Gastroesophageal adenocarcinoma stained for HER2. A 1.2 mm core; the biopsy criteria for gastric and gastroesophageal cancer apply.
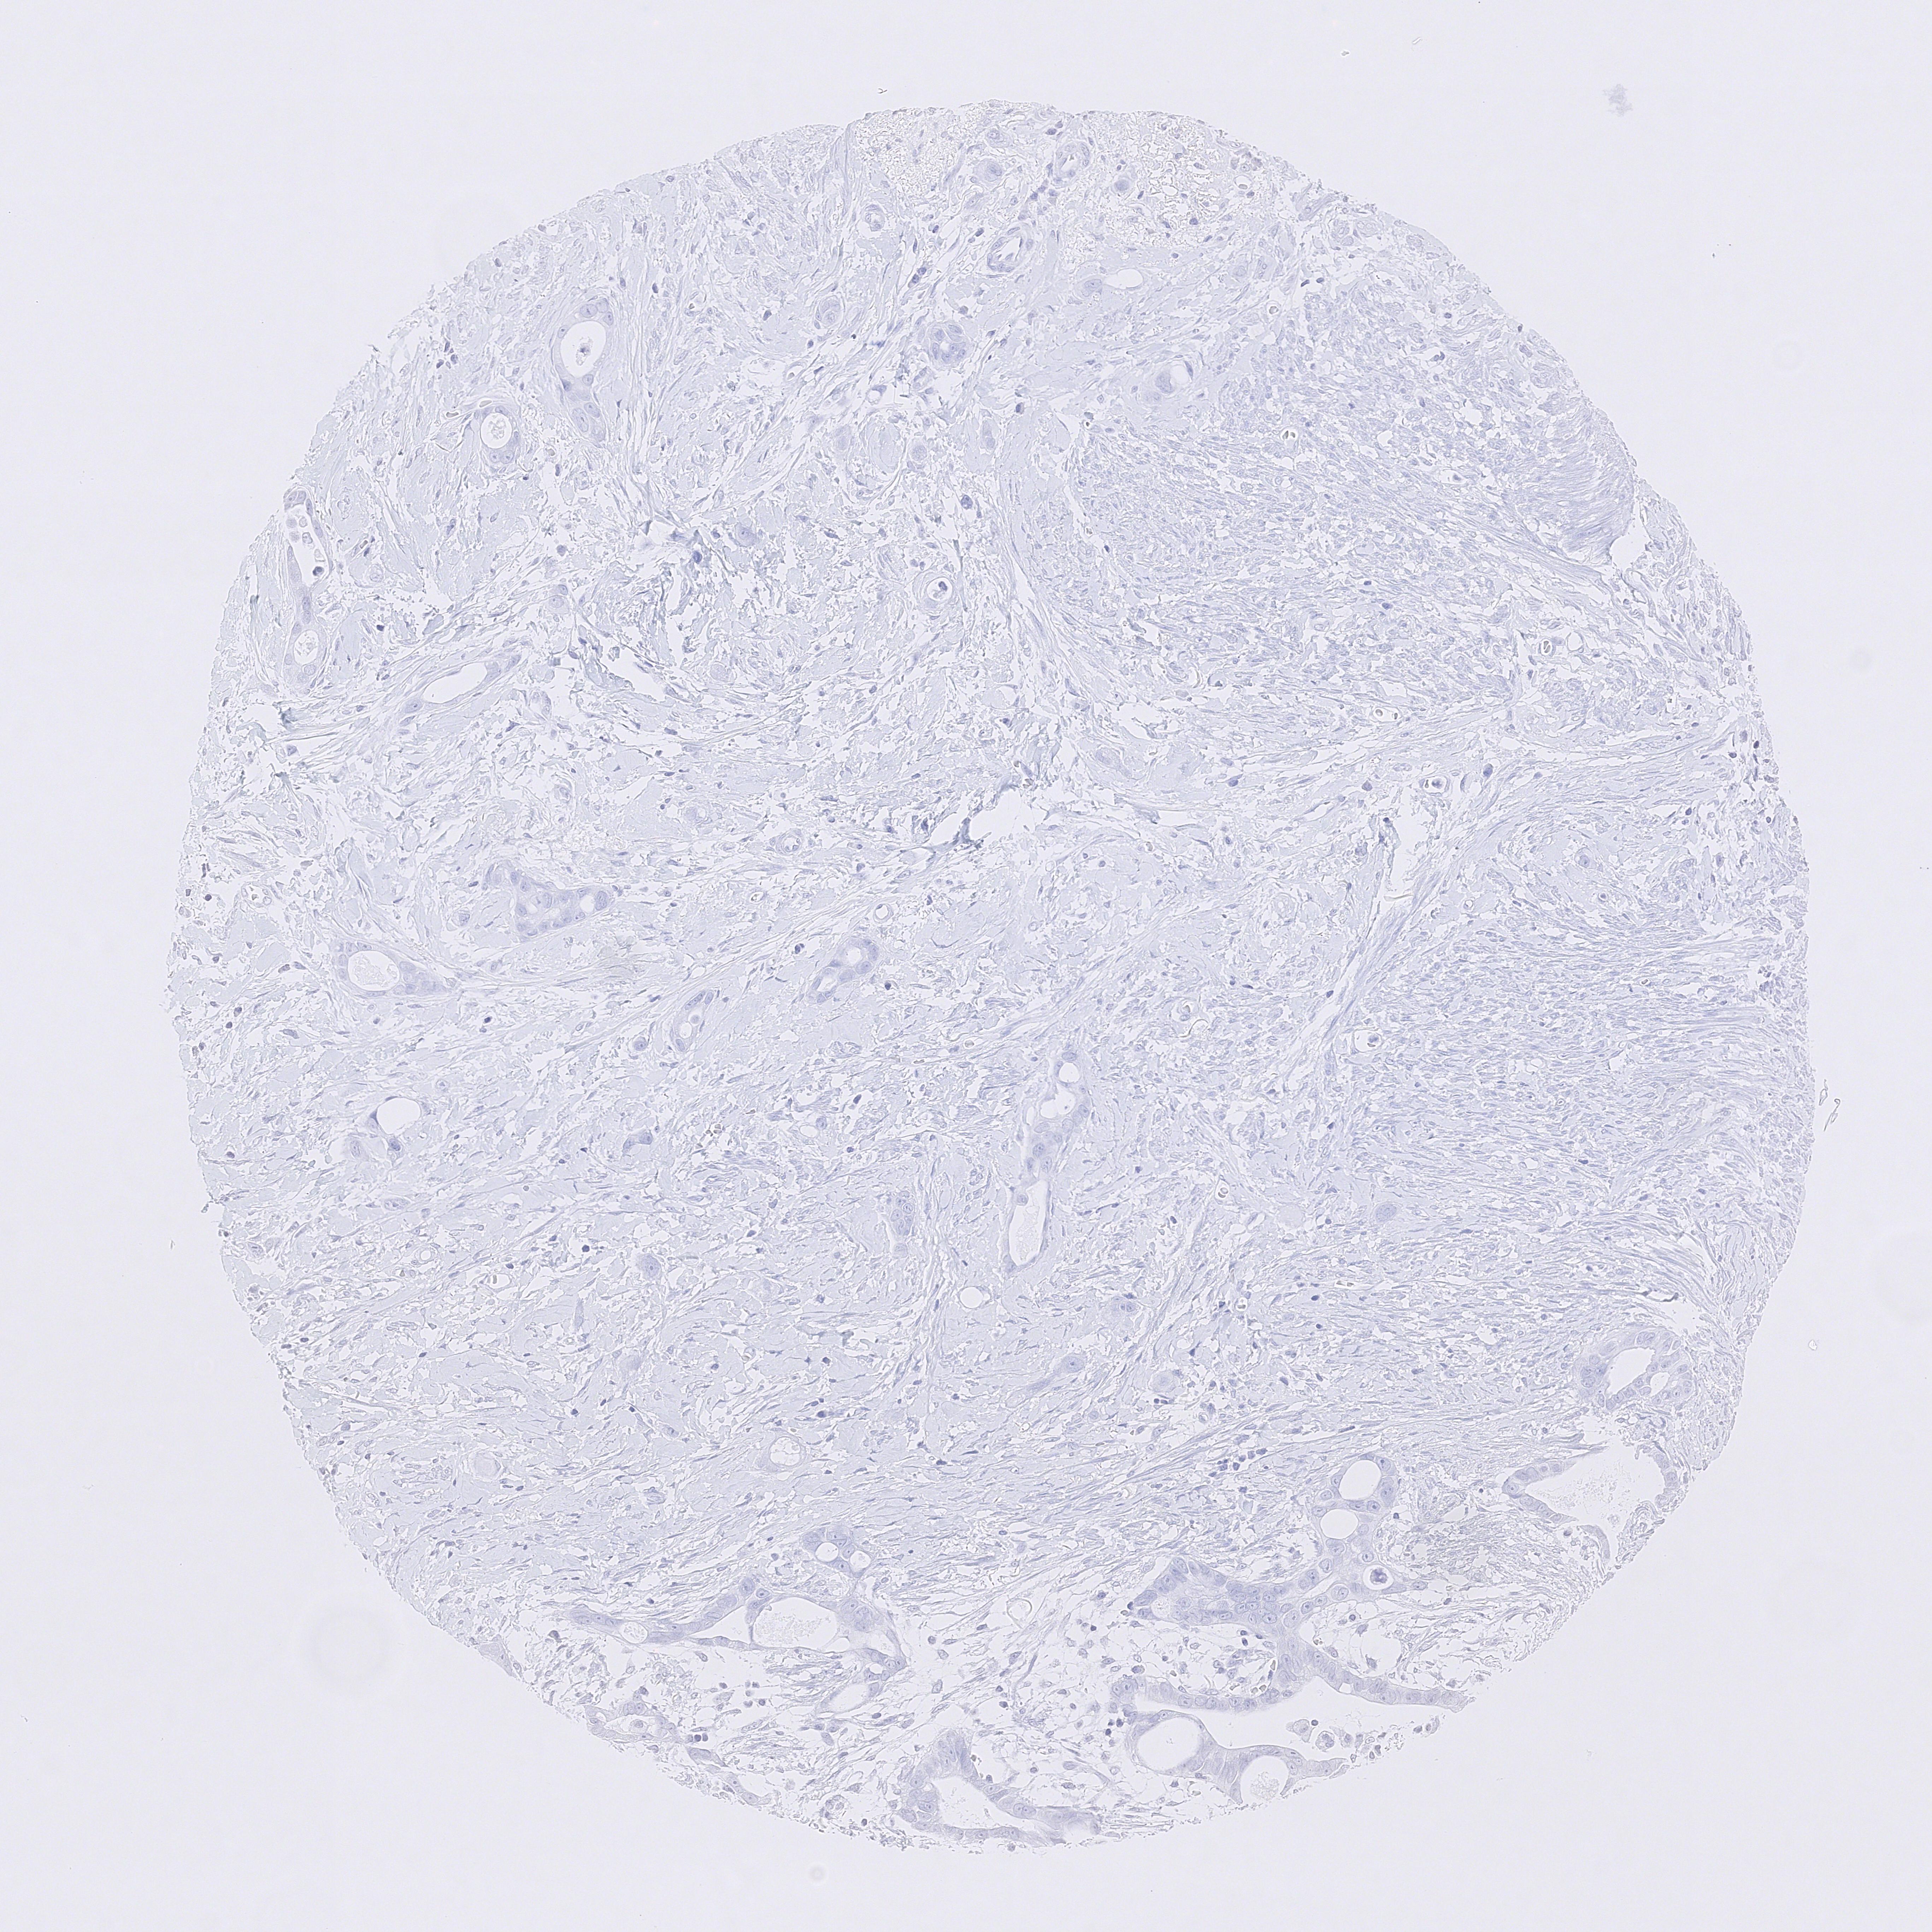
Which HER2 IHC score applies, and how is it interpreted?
HER2 score: 0, negative. This score means no group of 5 or more tumor cells with membrane staining.